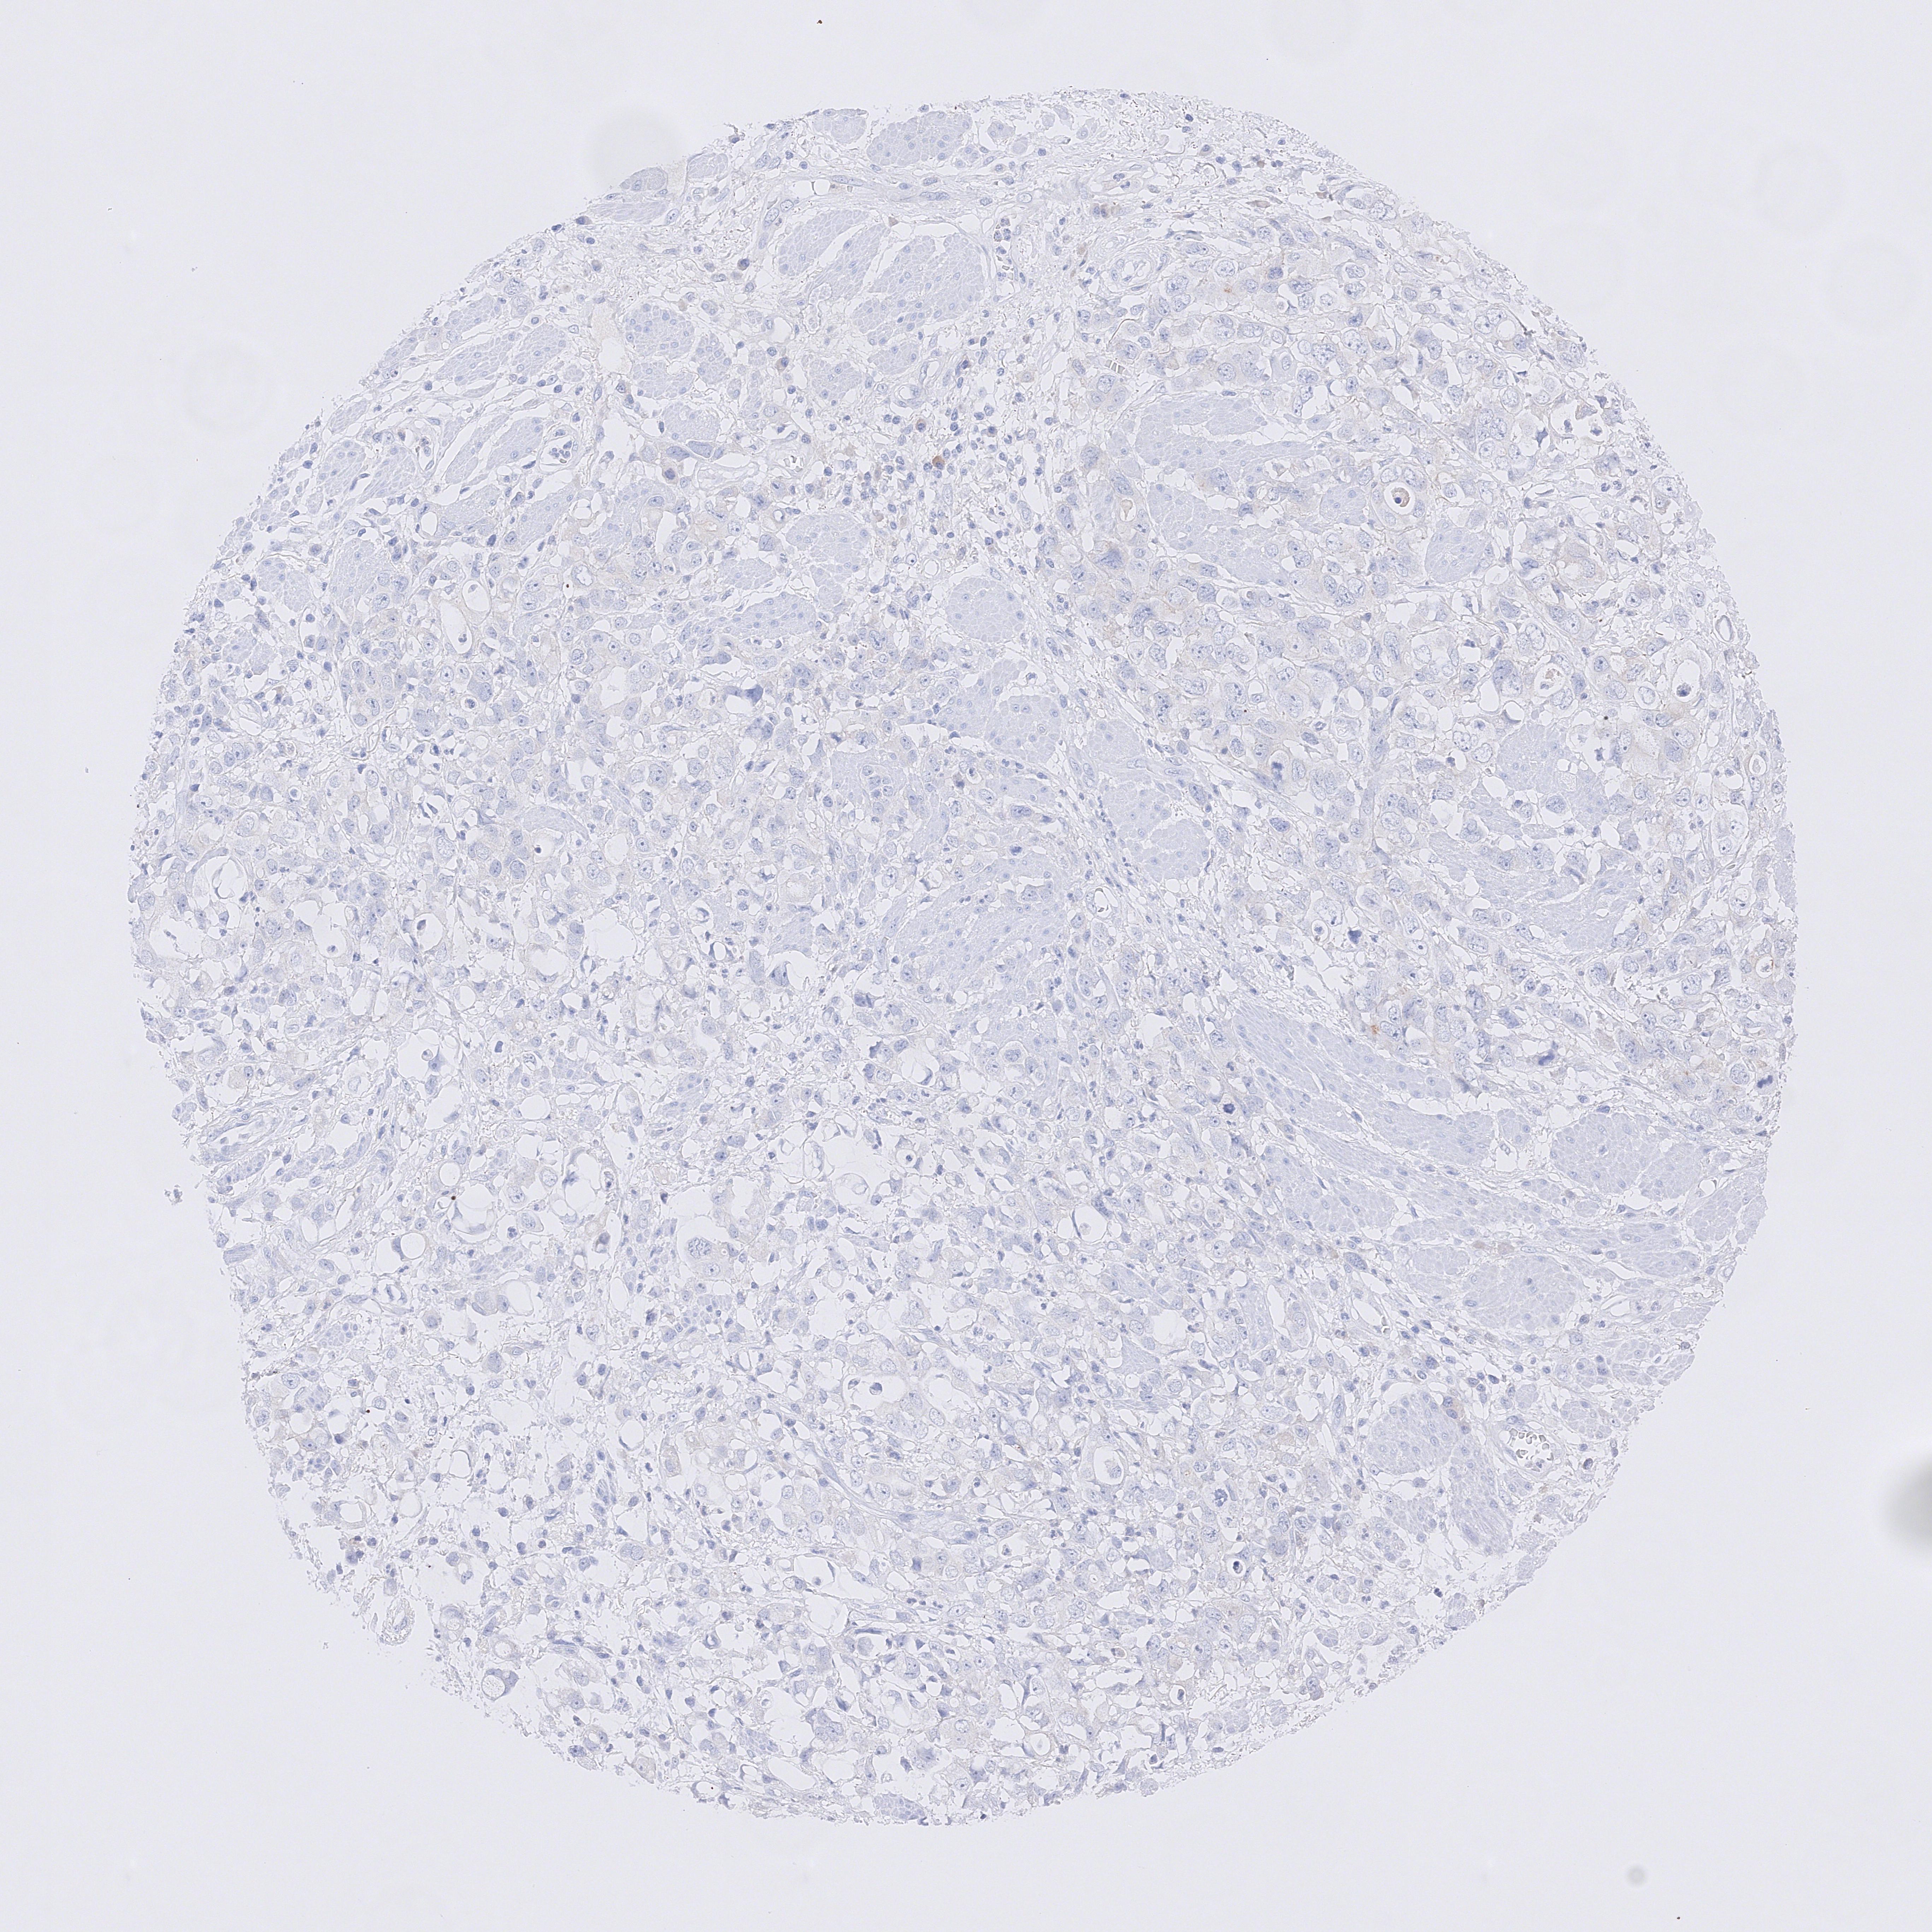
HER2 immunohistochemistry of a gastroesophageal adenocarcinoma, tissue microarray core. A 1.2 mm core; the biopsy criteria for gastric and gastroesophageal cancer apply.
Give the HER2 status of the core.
HER2 status: negative.